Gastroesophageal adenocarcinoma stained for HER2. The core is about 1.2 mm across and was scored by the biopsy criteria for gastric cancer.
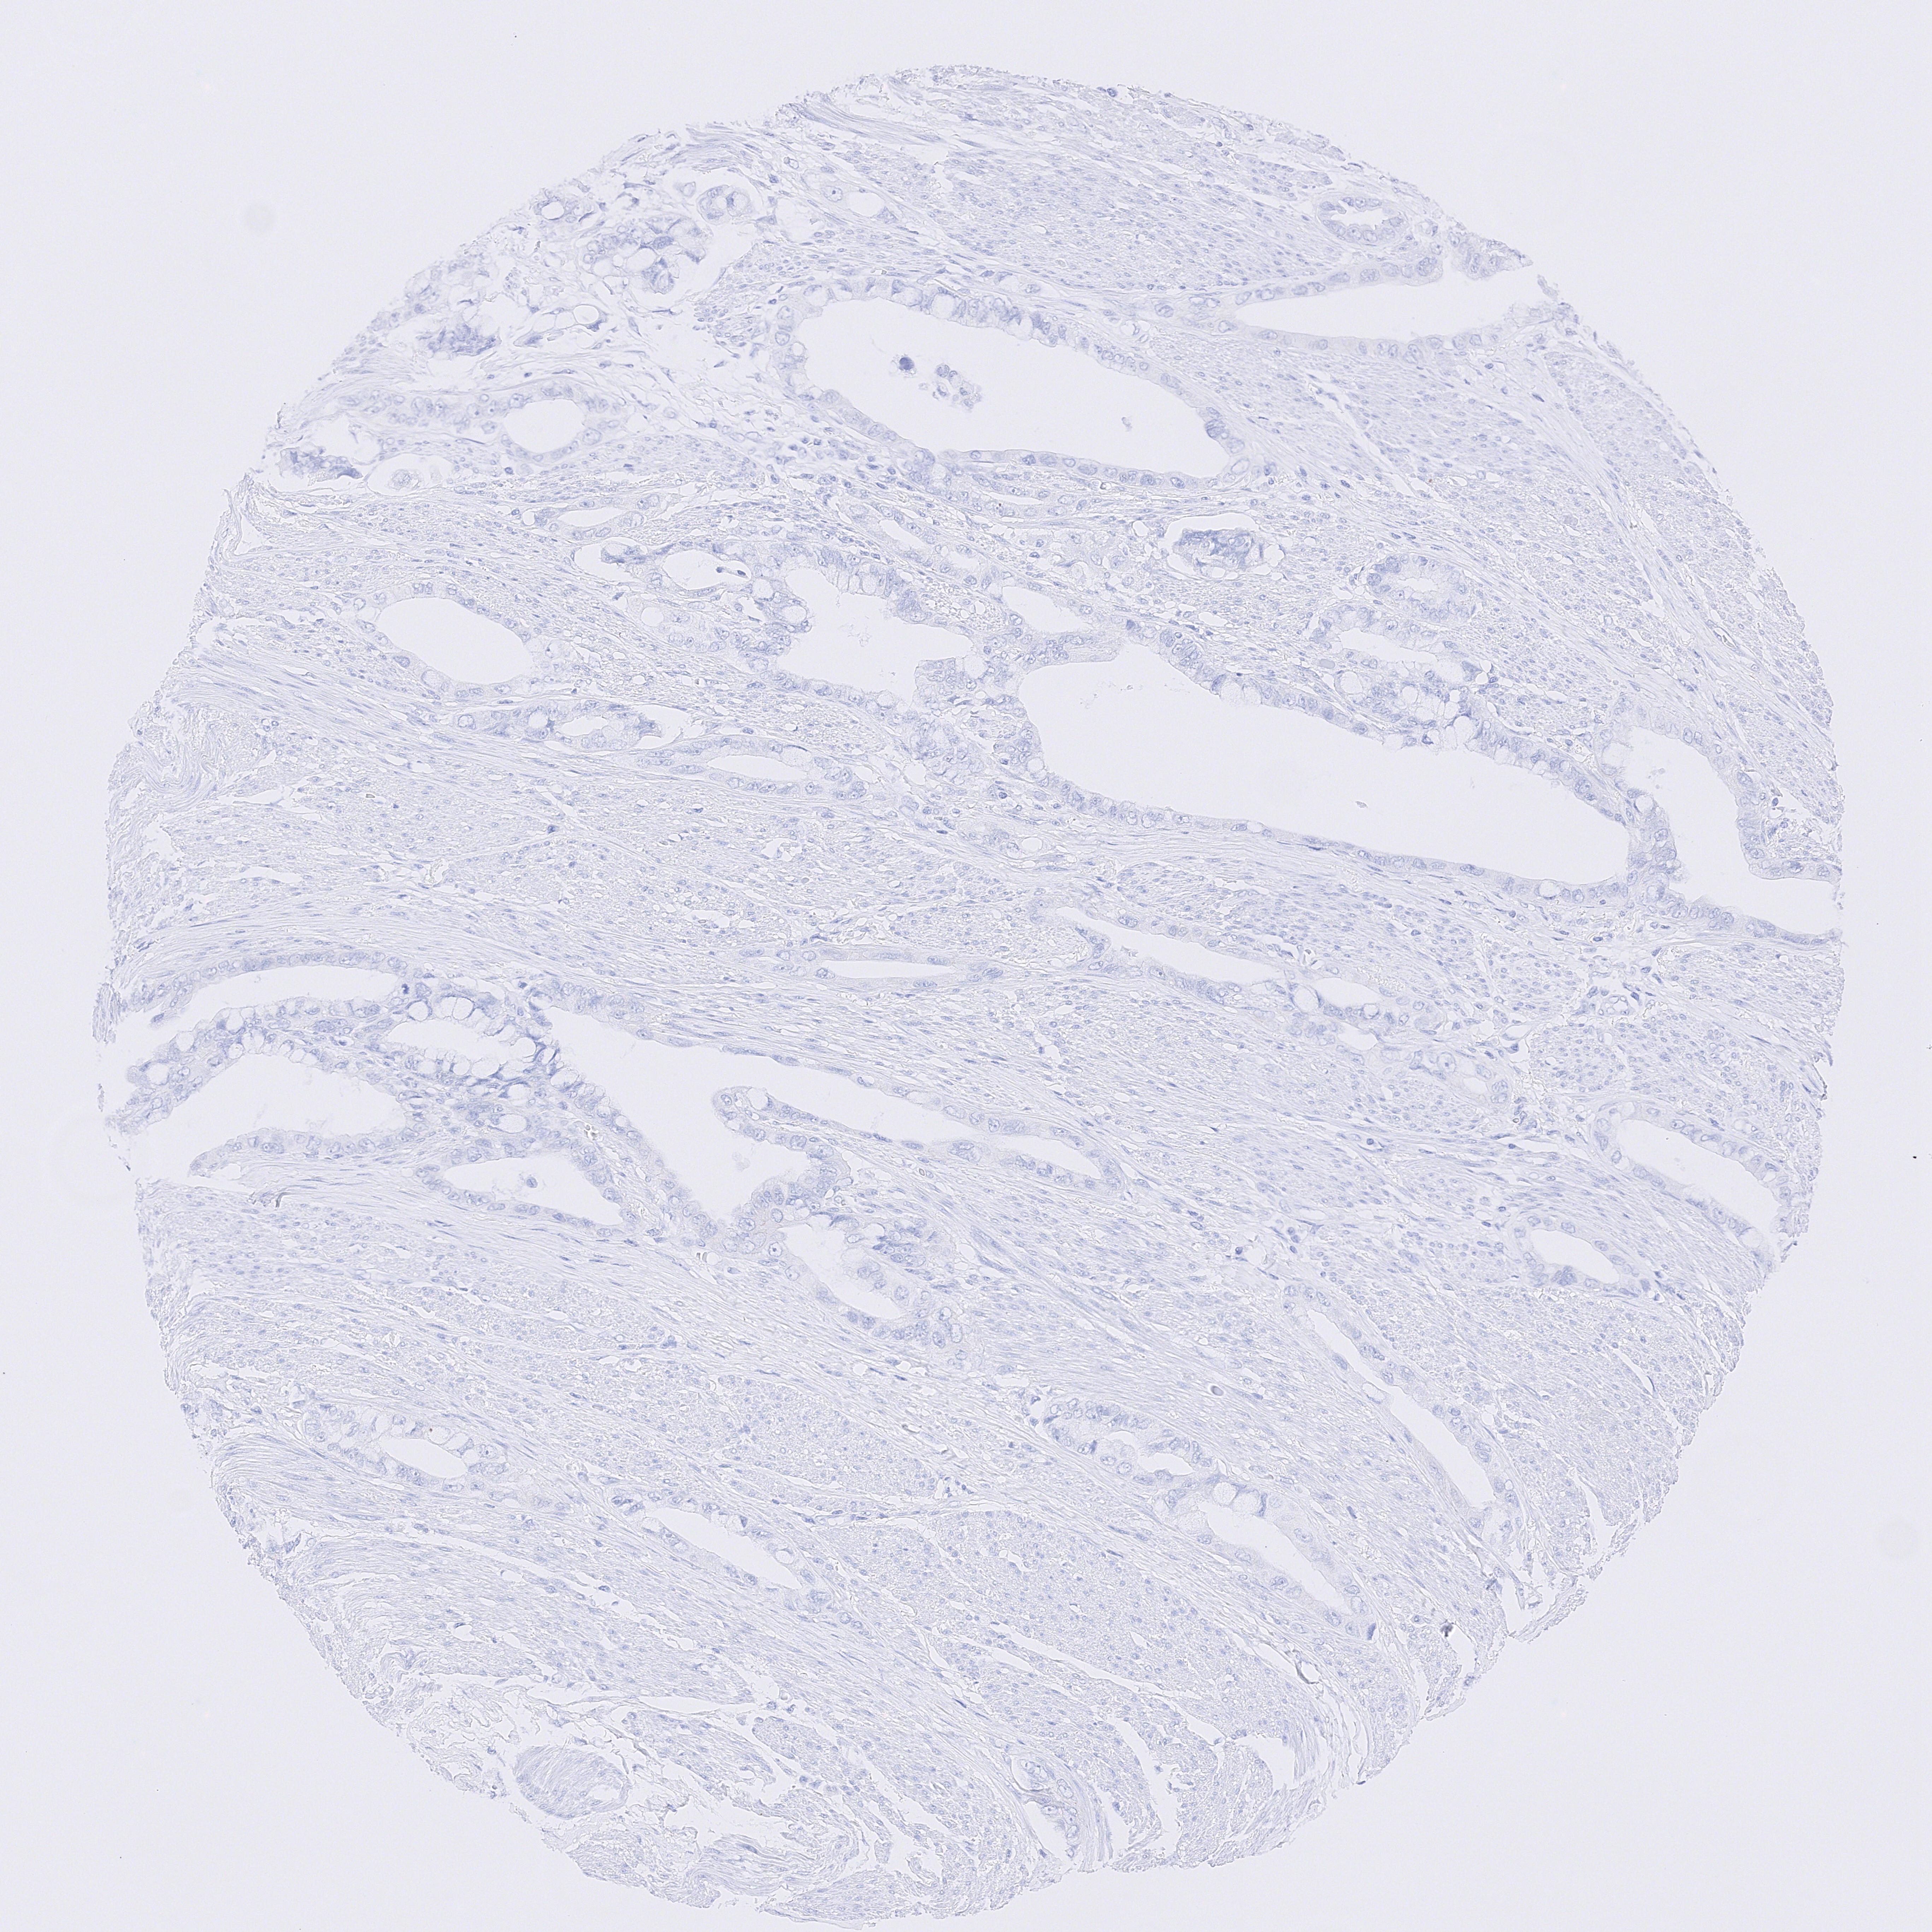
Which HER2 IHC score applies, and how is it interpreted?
IHC score: 0, negative. This score means no group of 5 or more tumor cells with membrane staining.